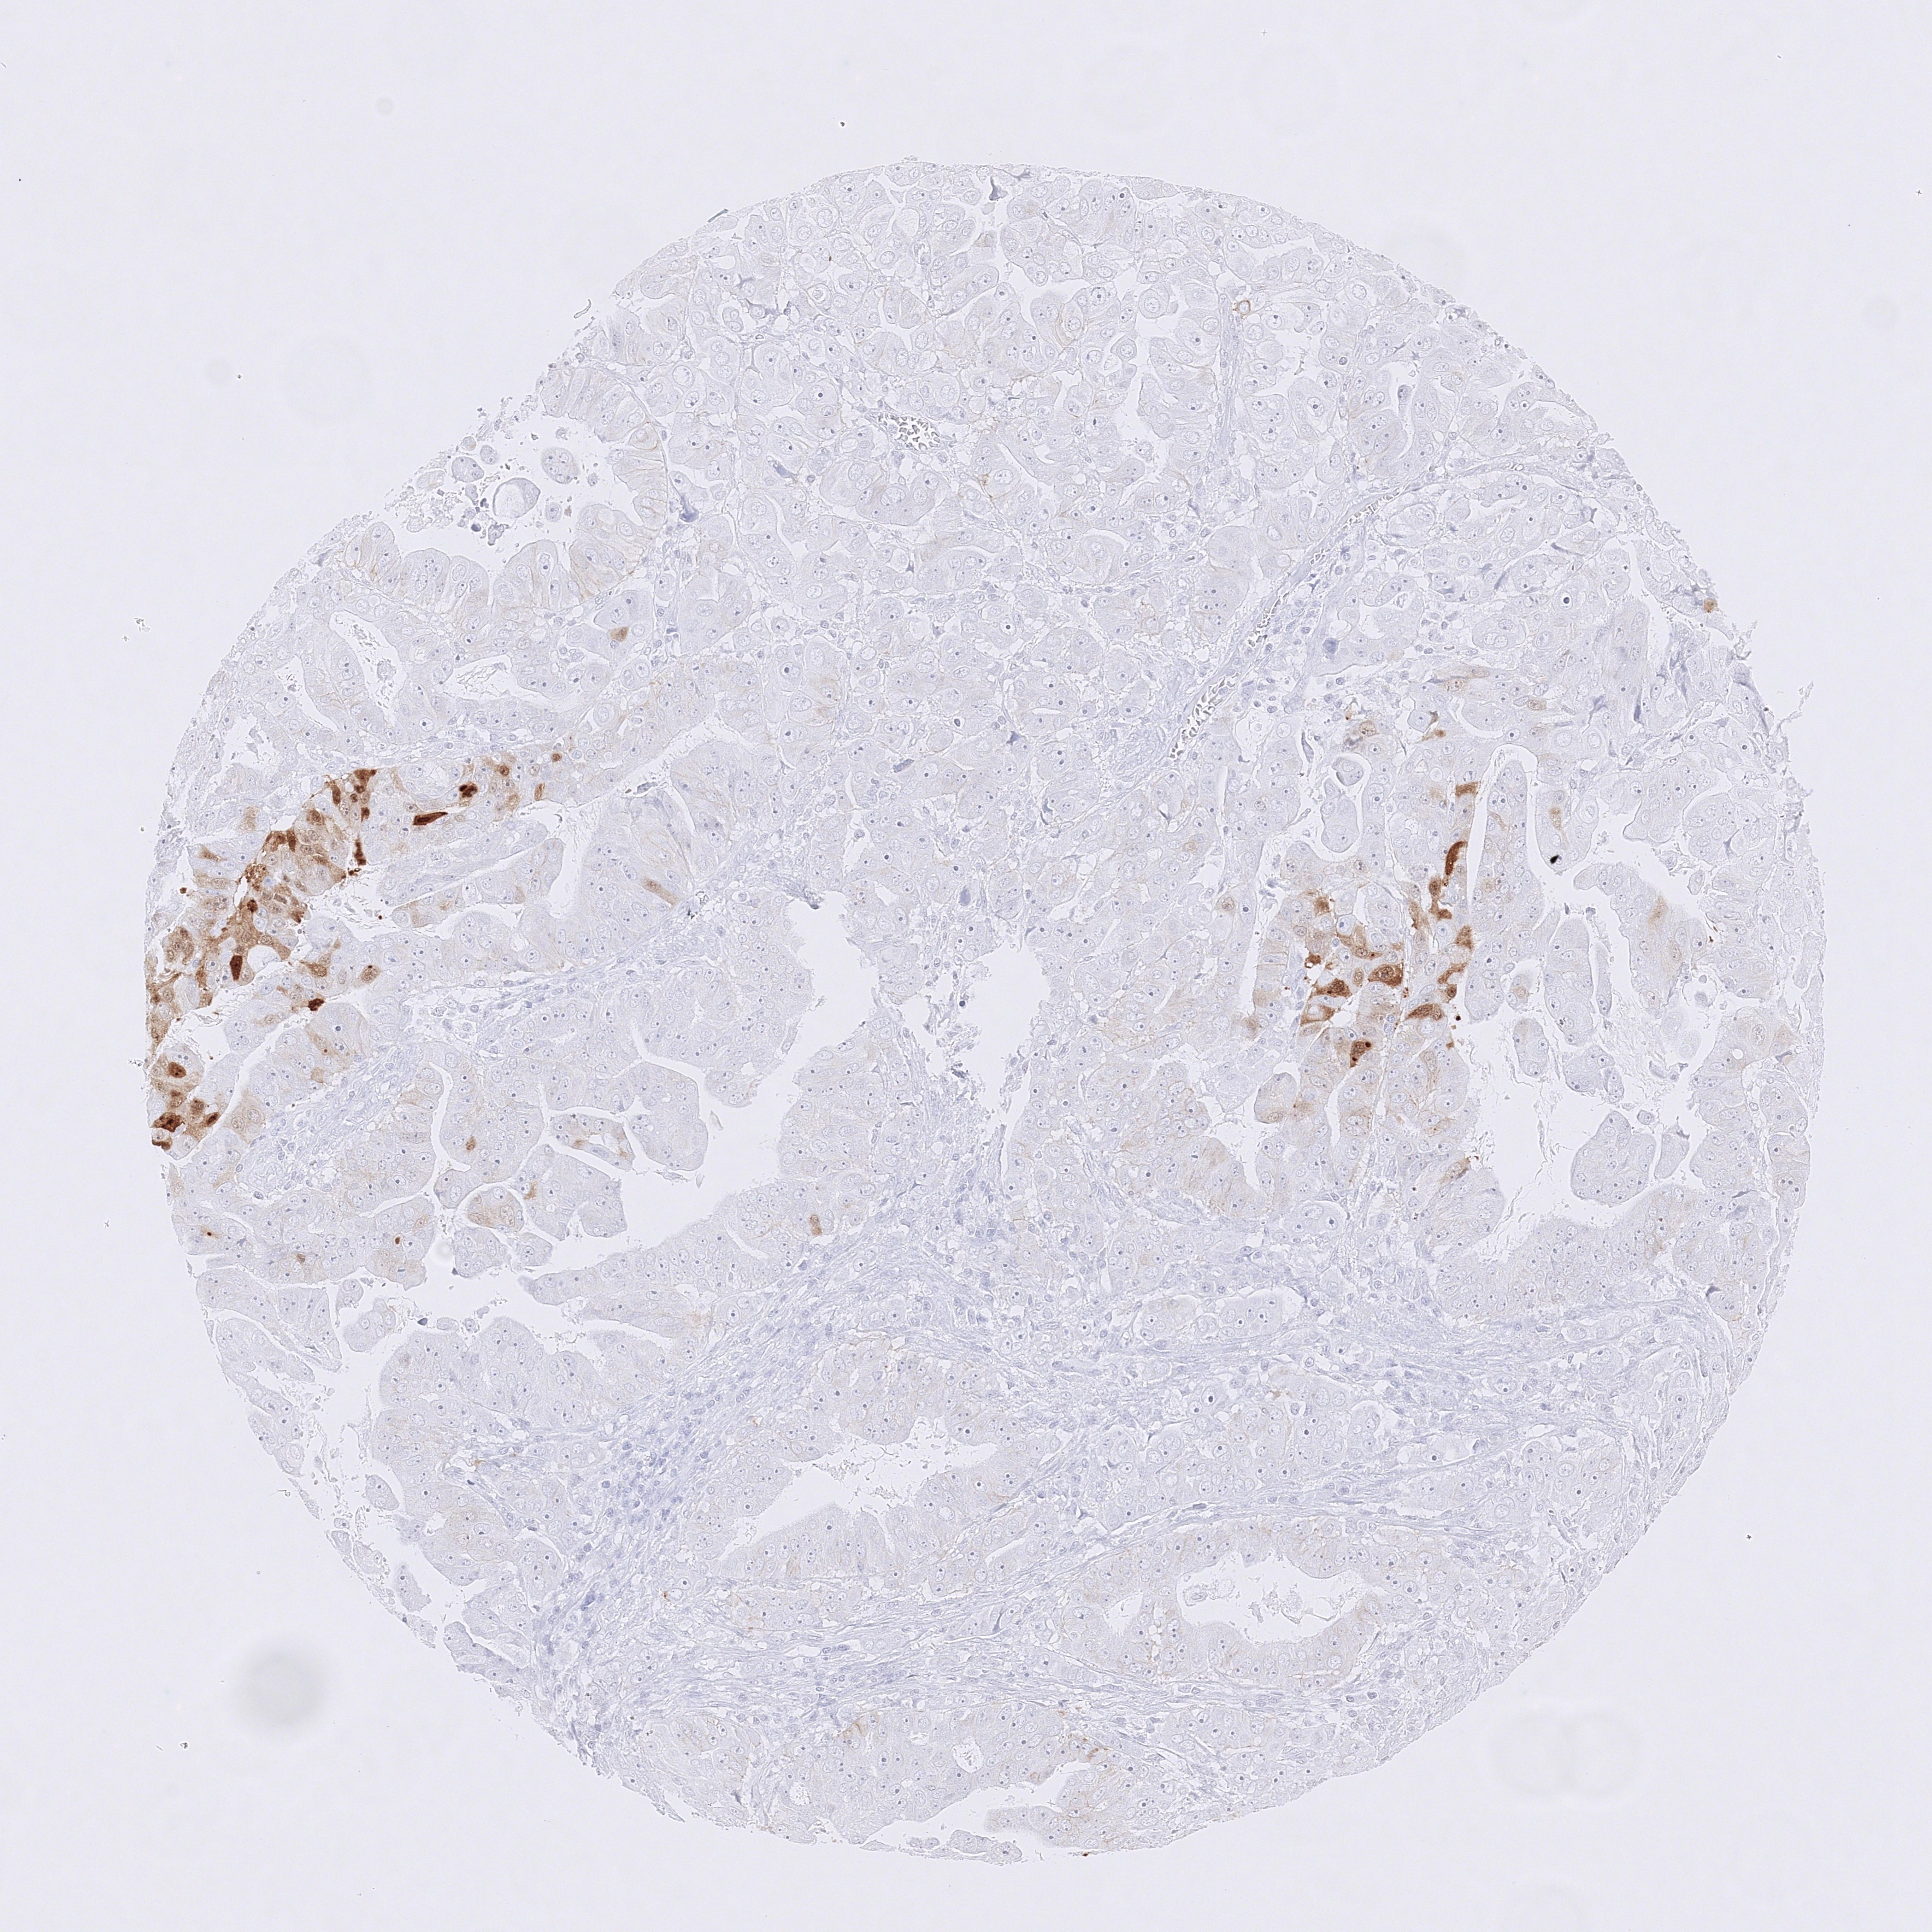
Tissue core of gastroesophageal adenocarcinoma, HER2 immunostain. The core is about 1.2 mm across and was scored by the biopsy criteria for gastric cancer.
{"her2_ihc_score": "1+", "interpretation": "negative"}